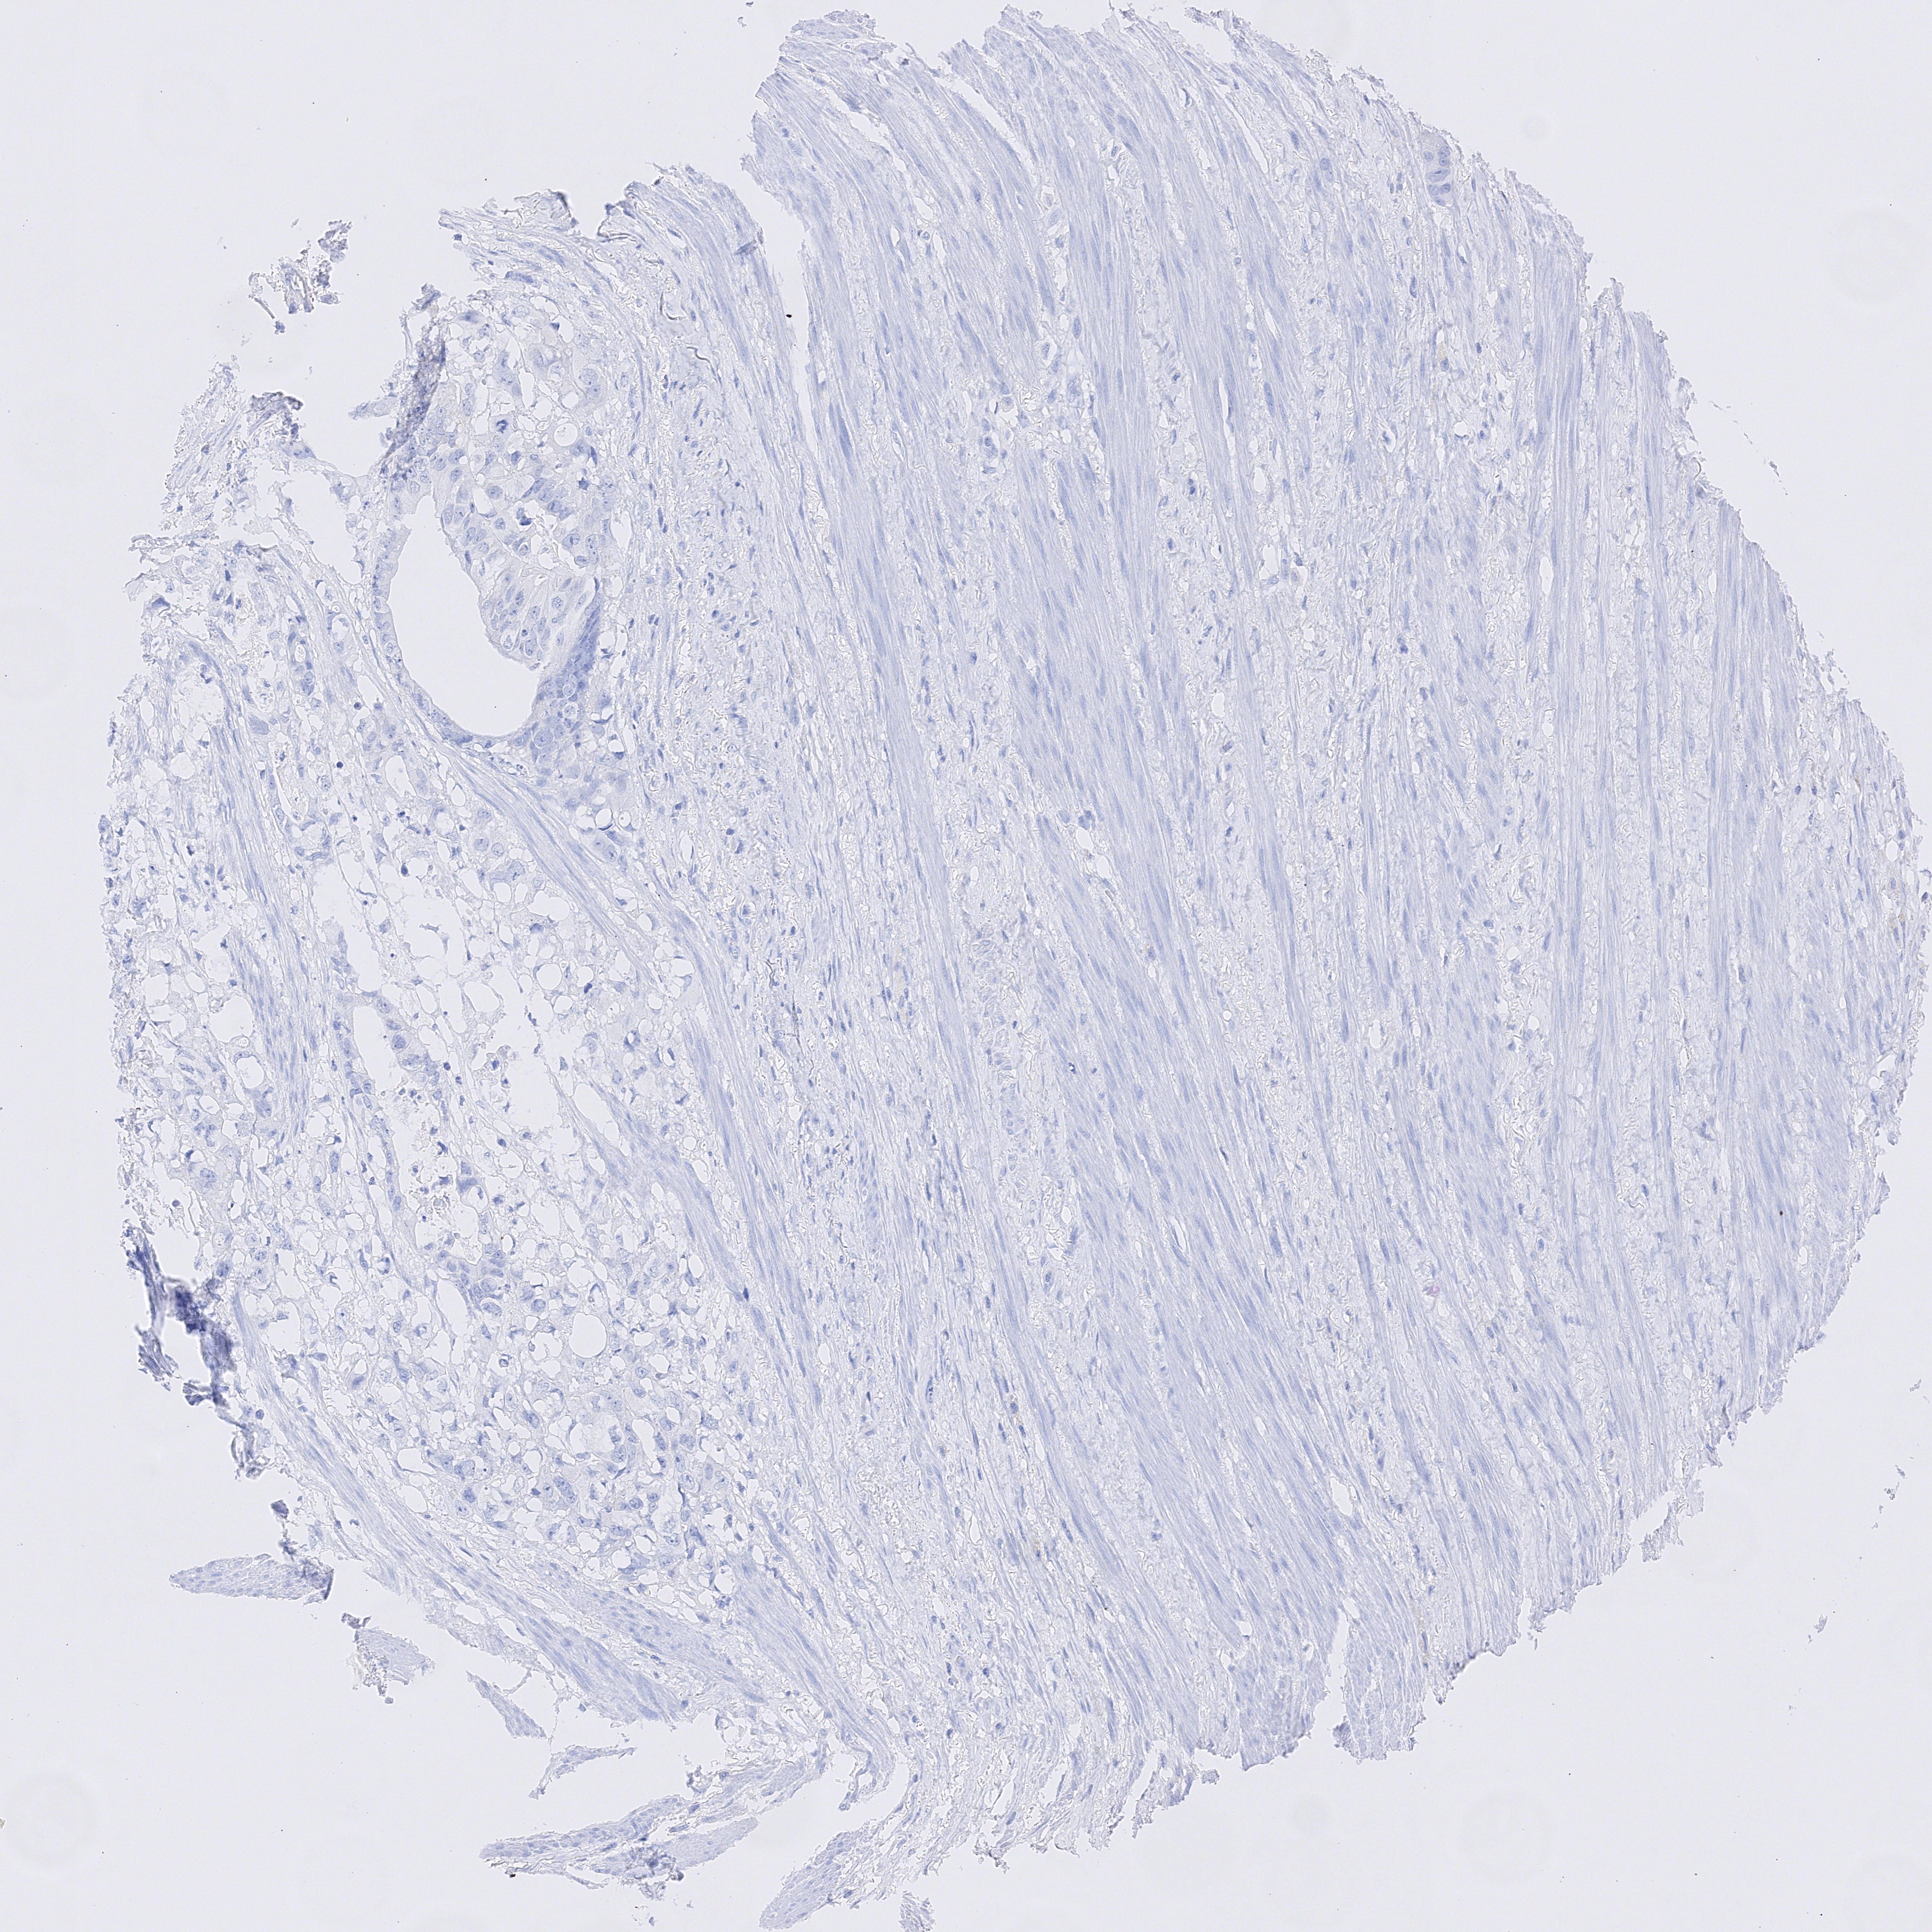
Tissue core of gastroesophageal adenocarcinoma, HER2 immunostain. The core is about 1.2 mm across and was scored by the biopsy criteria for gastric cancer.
This core's HER2 status is negative.